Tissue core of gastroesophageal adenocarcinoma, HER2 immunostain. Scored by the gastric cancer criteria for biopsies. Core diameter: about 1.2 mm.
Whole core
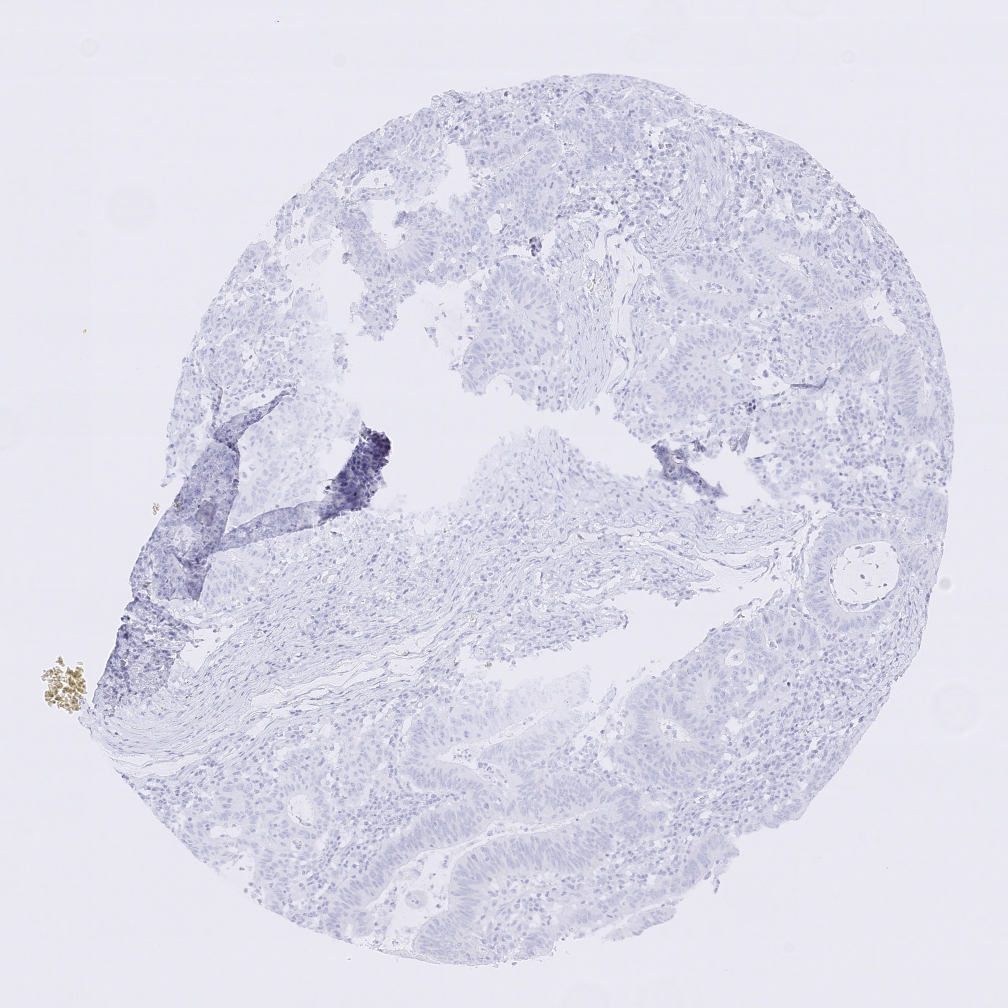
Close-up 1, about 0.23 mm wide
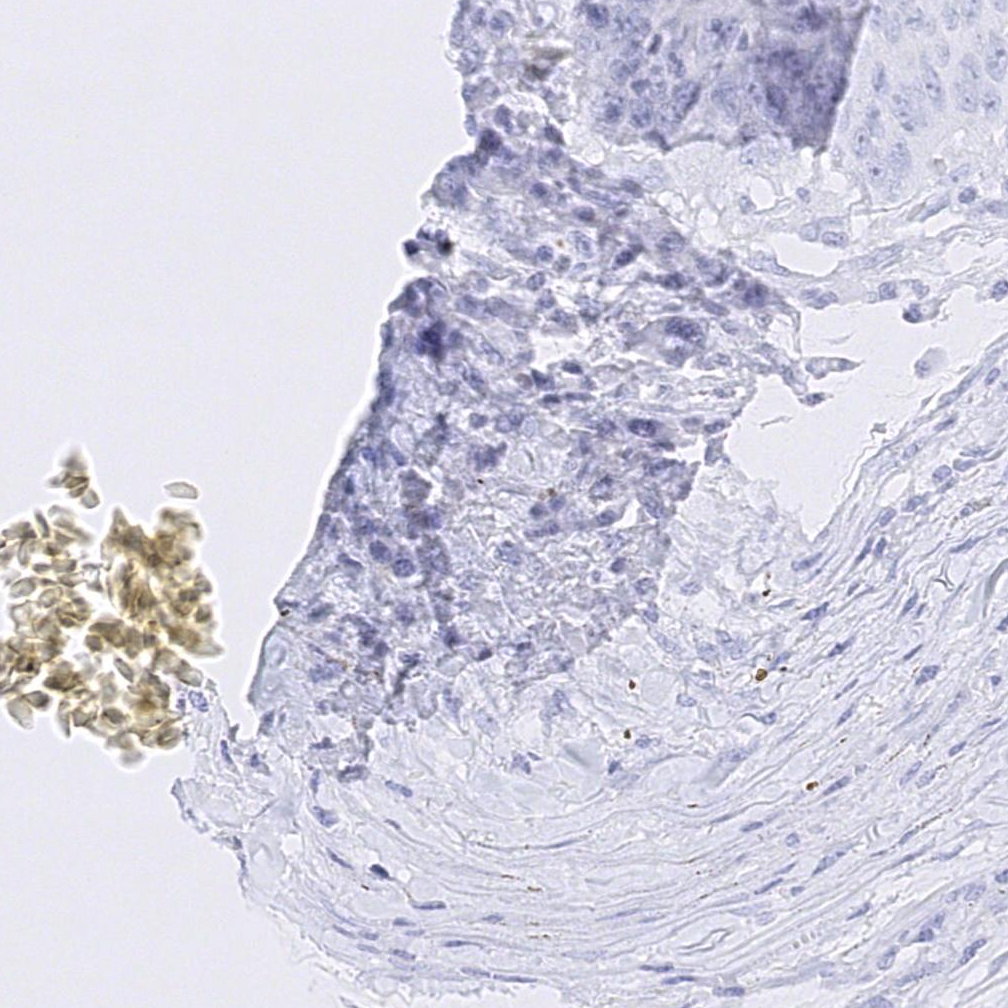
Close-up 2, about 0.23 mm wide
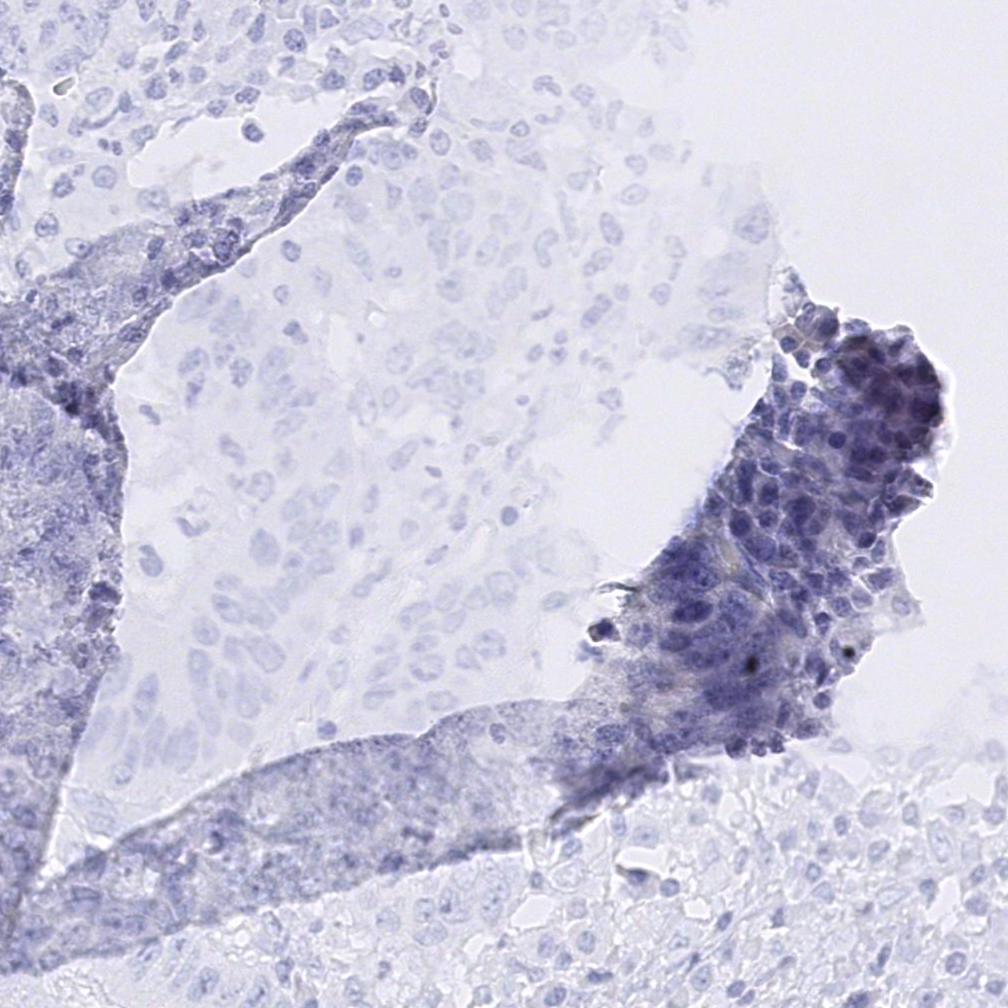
IHC score: 0
Interpretation: negative